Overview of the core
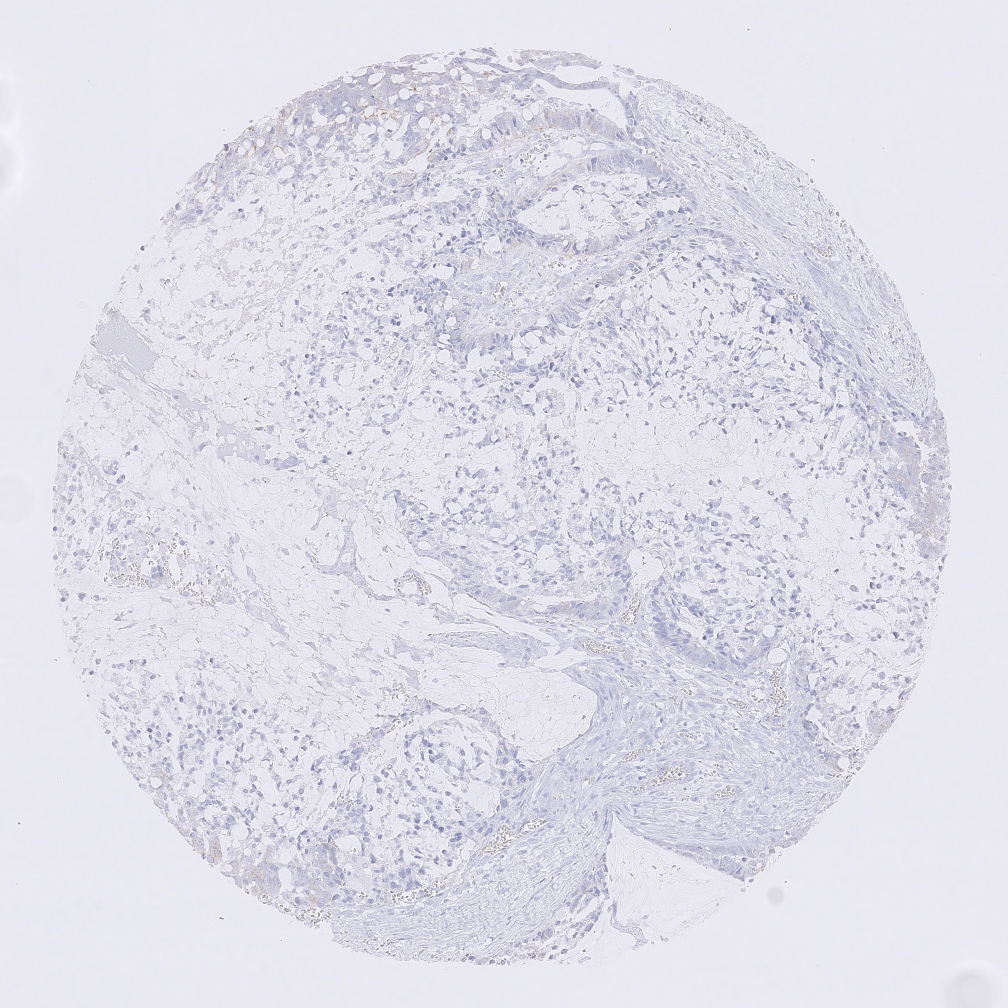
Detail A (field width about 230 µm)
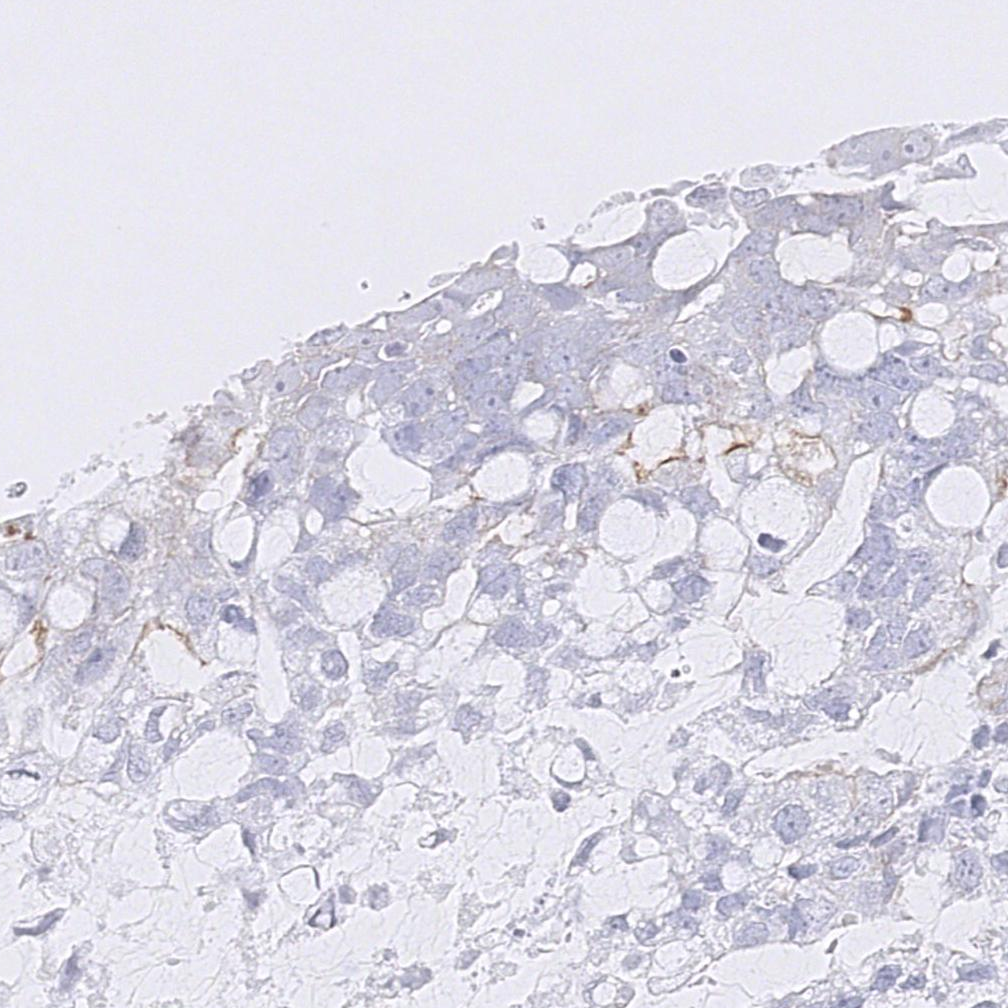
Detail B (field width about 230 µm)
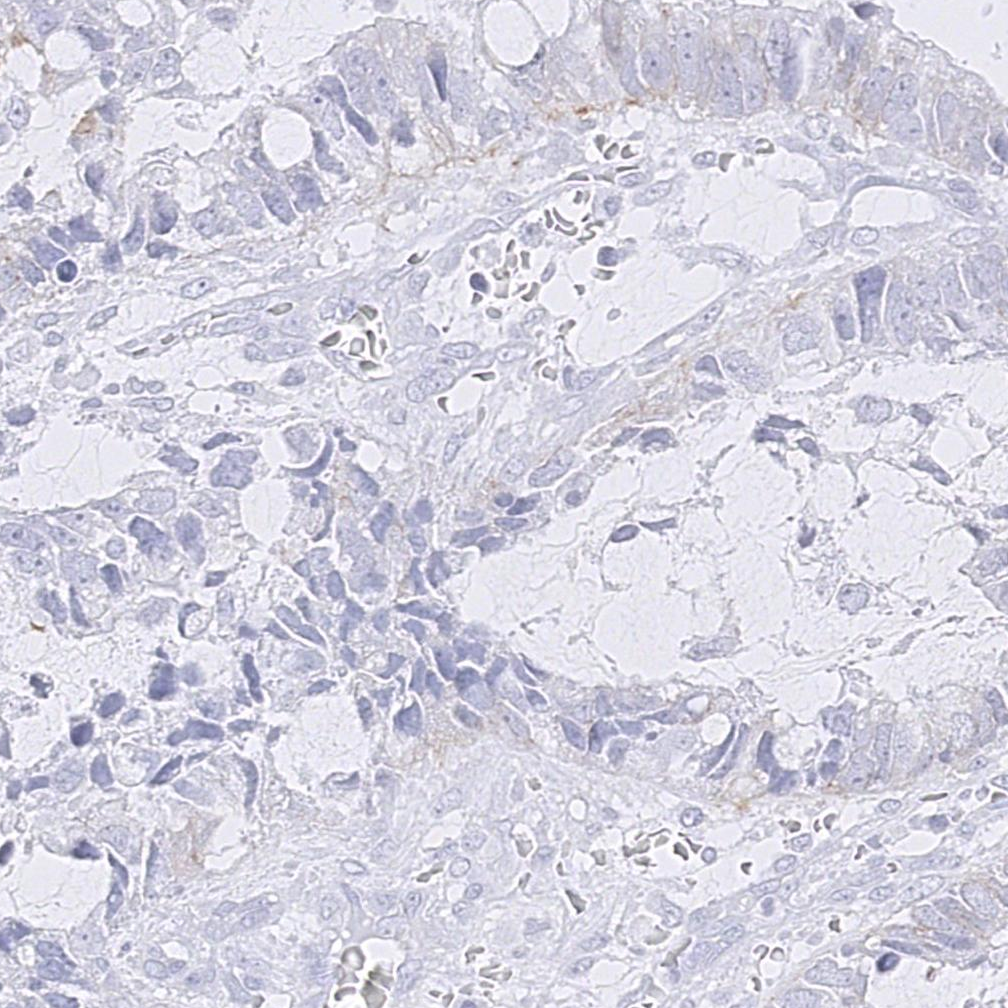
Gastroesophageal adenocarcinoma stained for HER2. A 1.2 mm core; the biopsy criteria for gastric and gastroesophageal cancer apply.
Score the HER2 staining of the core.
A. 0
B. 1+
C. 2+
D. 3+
A. 0